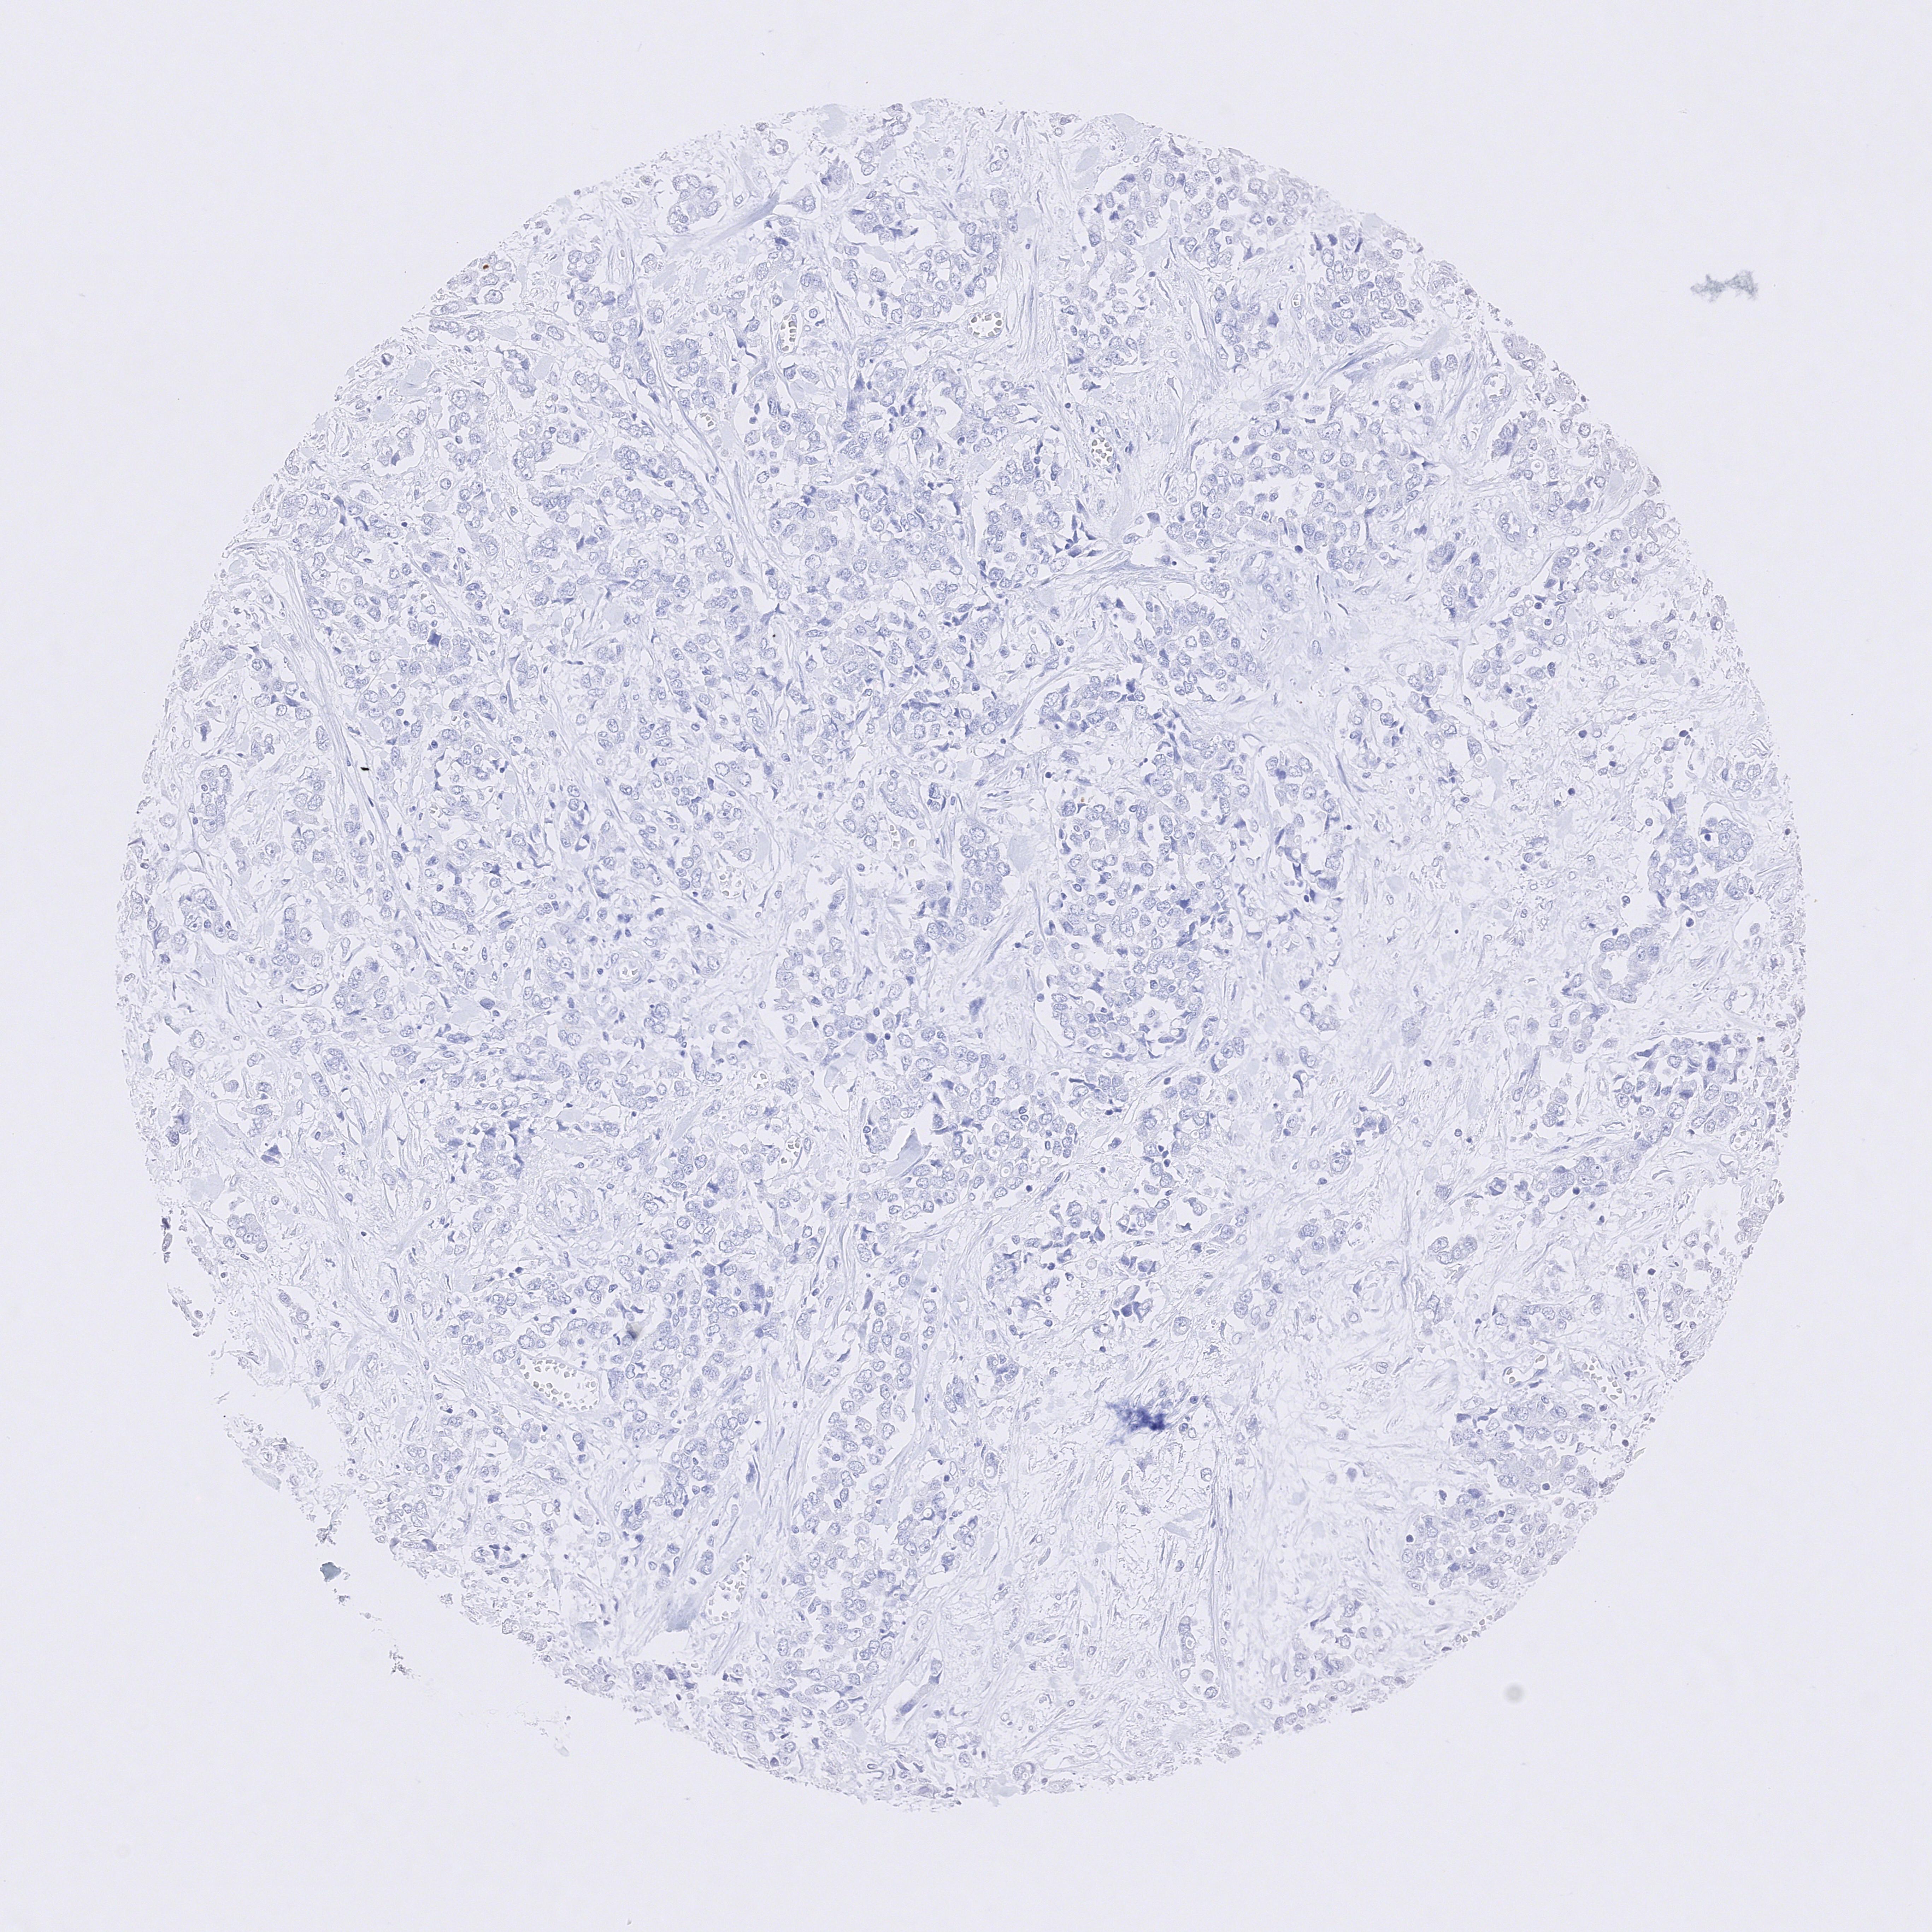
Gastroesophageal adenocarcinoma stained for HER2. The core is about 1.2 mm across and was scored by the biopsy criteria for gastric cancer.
IHC score: 0
Interpretation: negative